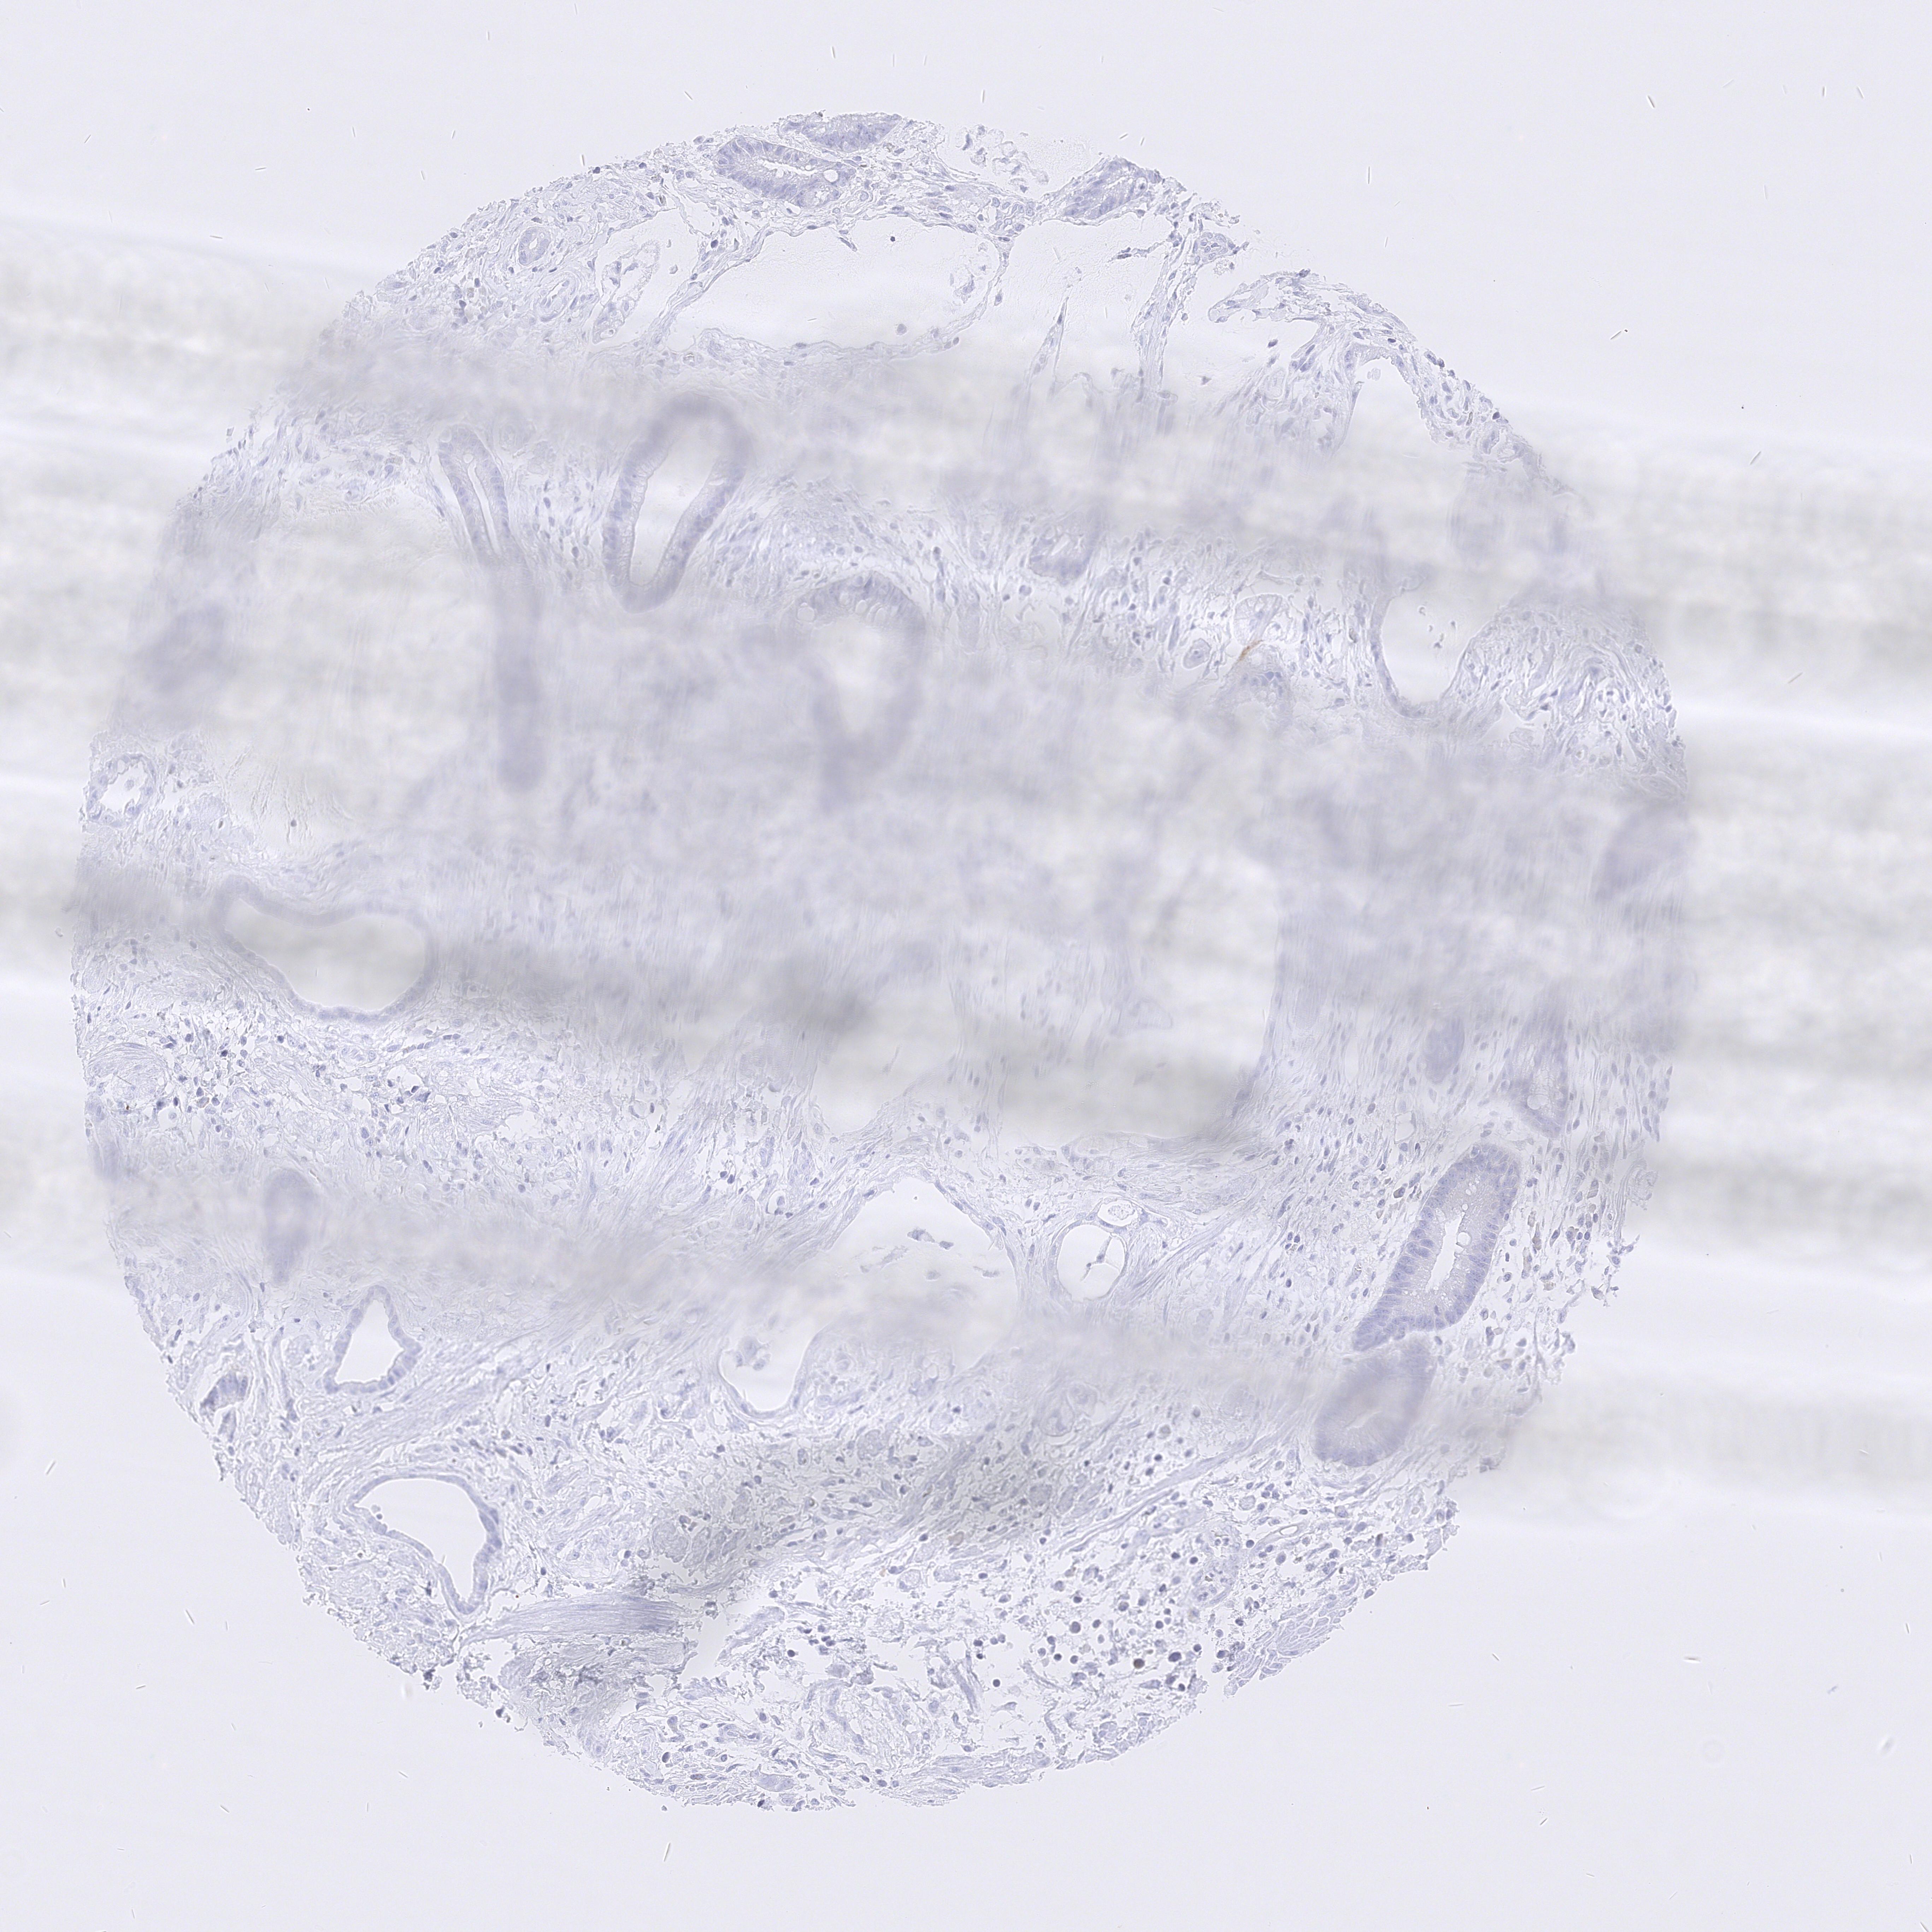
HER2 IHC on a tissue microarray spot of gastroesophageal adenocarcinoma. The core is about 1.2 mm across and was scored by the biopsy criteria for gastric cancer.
{"her2_ihc_score": "0", "interpretation": "negative"}